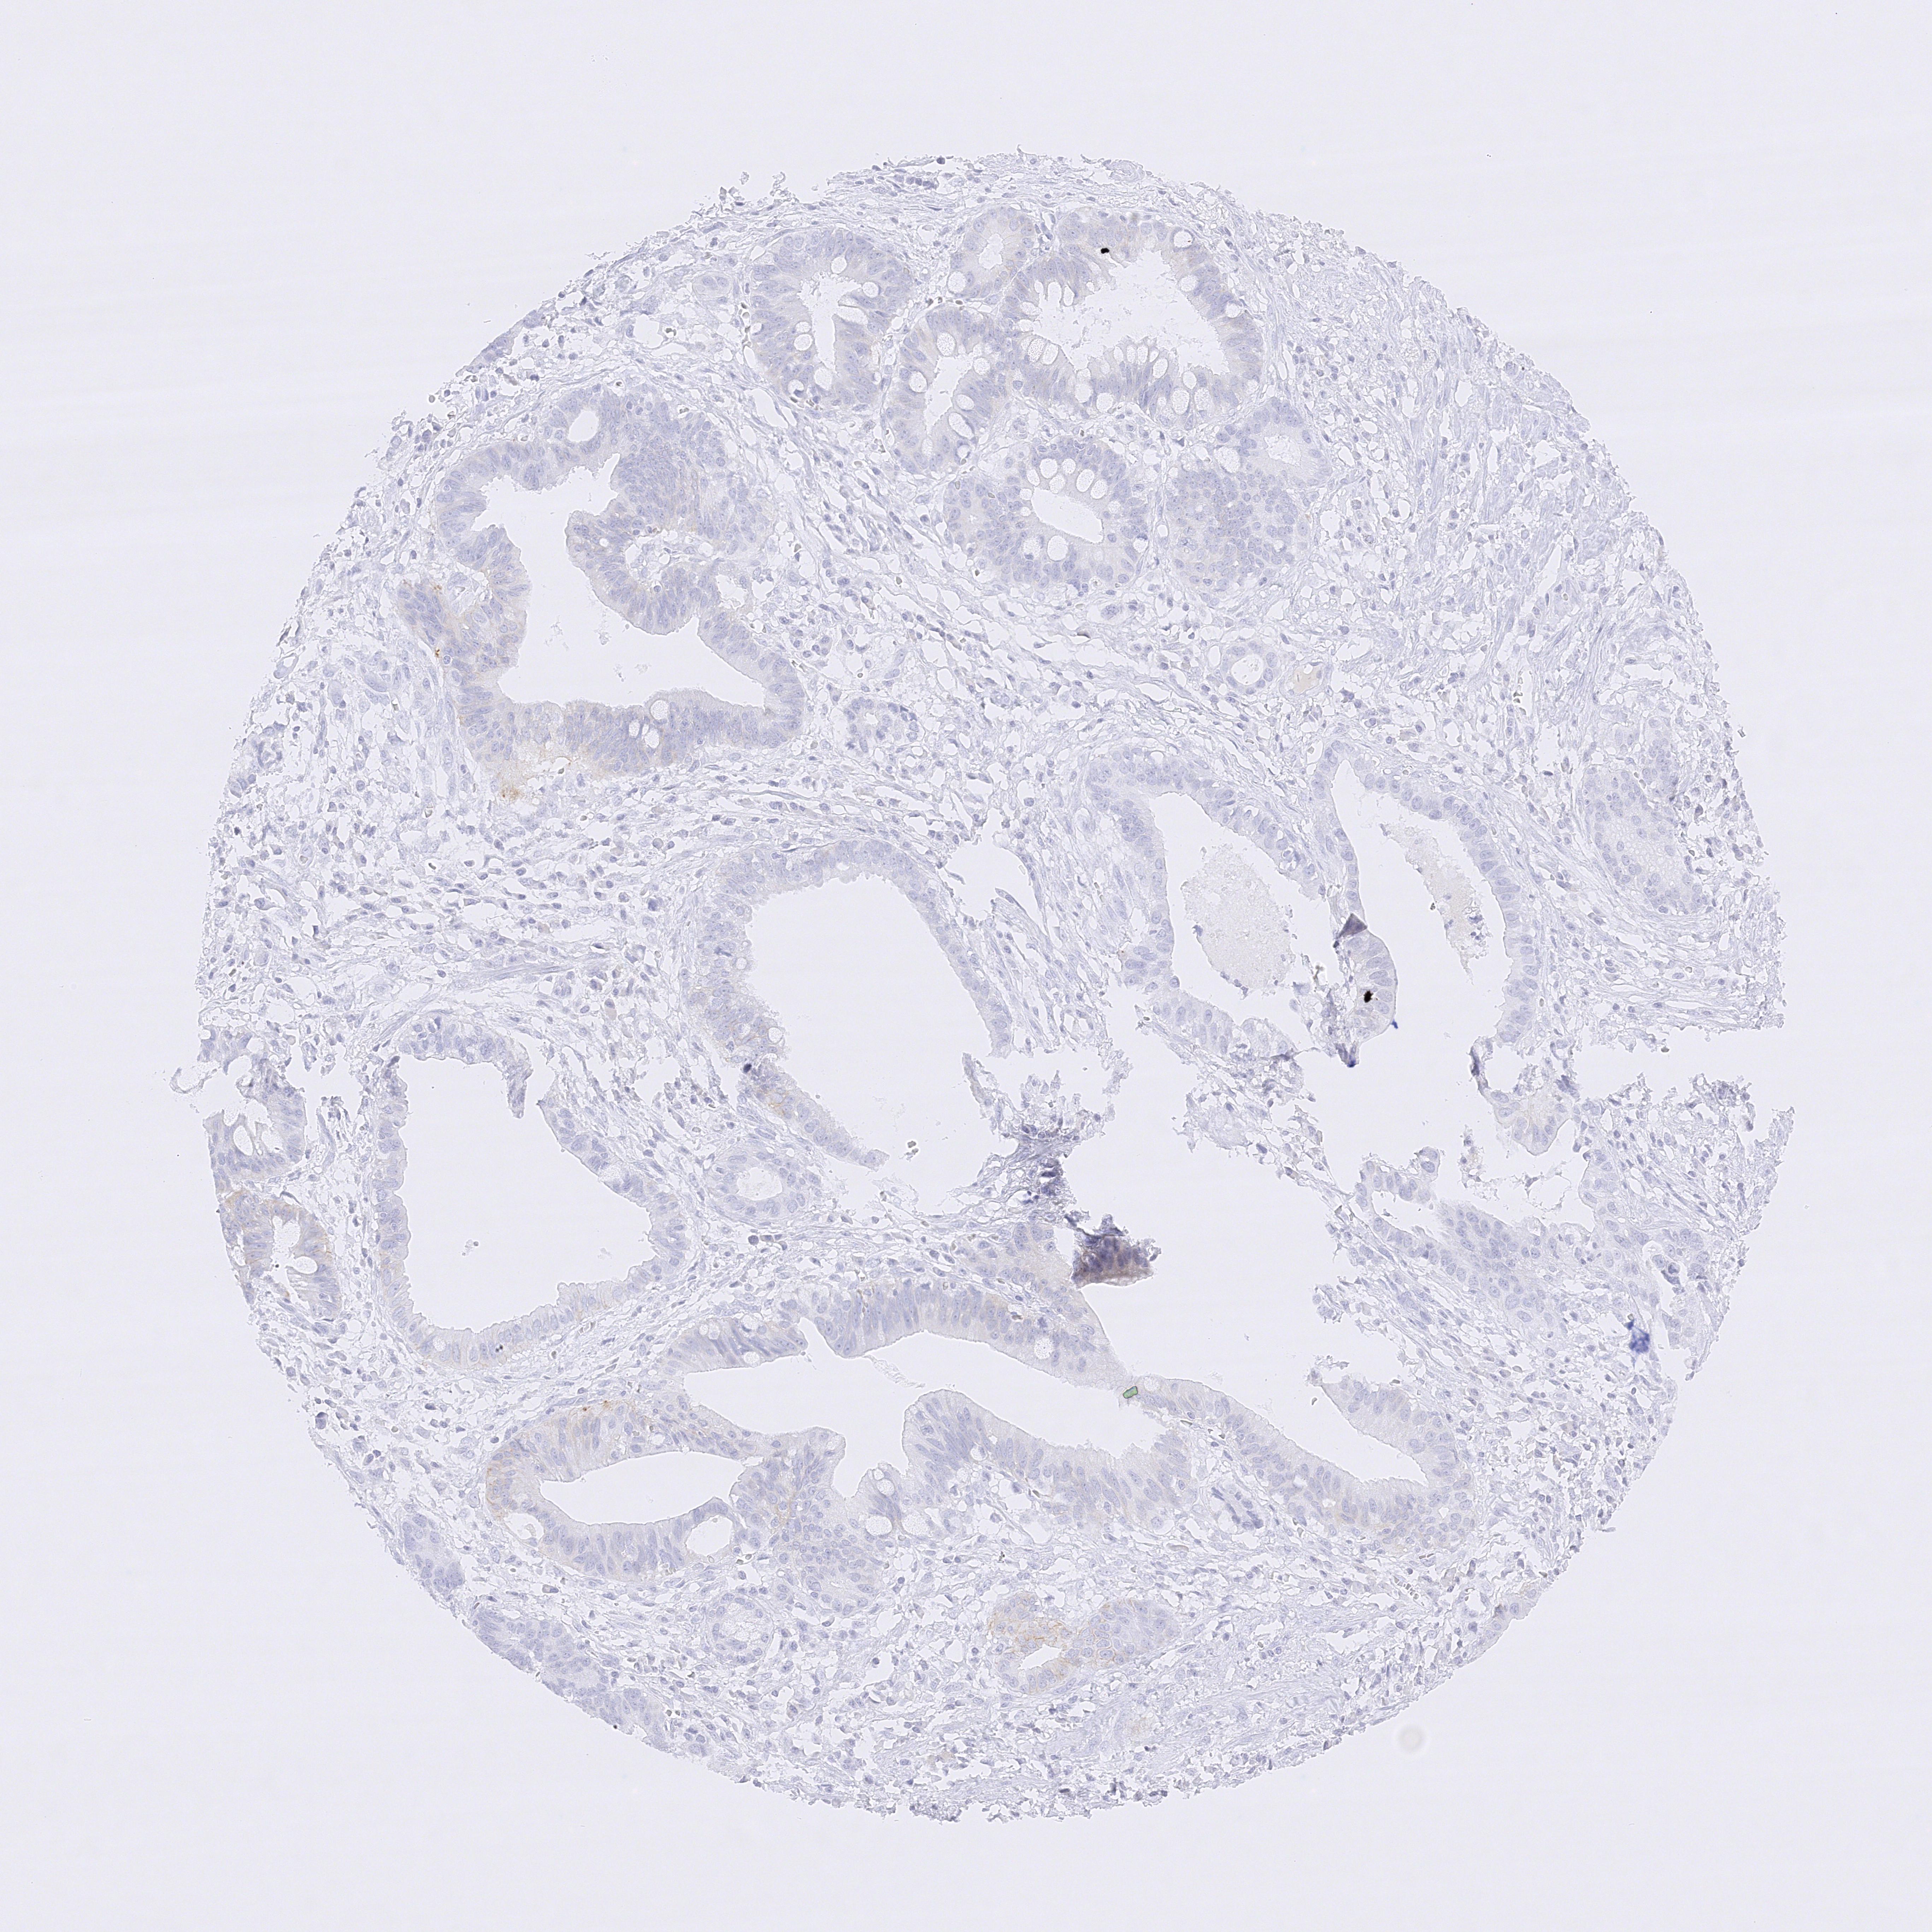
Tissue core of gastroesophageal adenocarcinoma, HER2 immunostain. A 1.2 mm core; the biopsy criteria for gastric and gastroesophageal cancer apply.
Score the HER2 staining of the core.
IHC score 0, negative.